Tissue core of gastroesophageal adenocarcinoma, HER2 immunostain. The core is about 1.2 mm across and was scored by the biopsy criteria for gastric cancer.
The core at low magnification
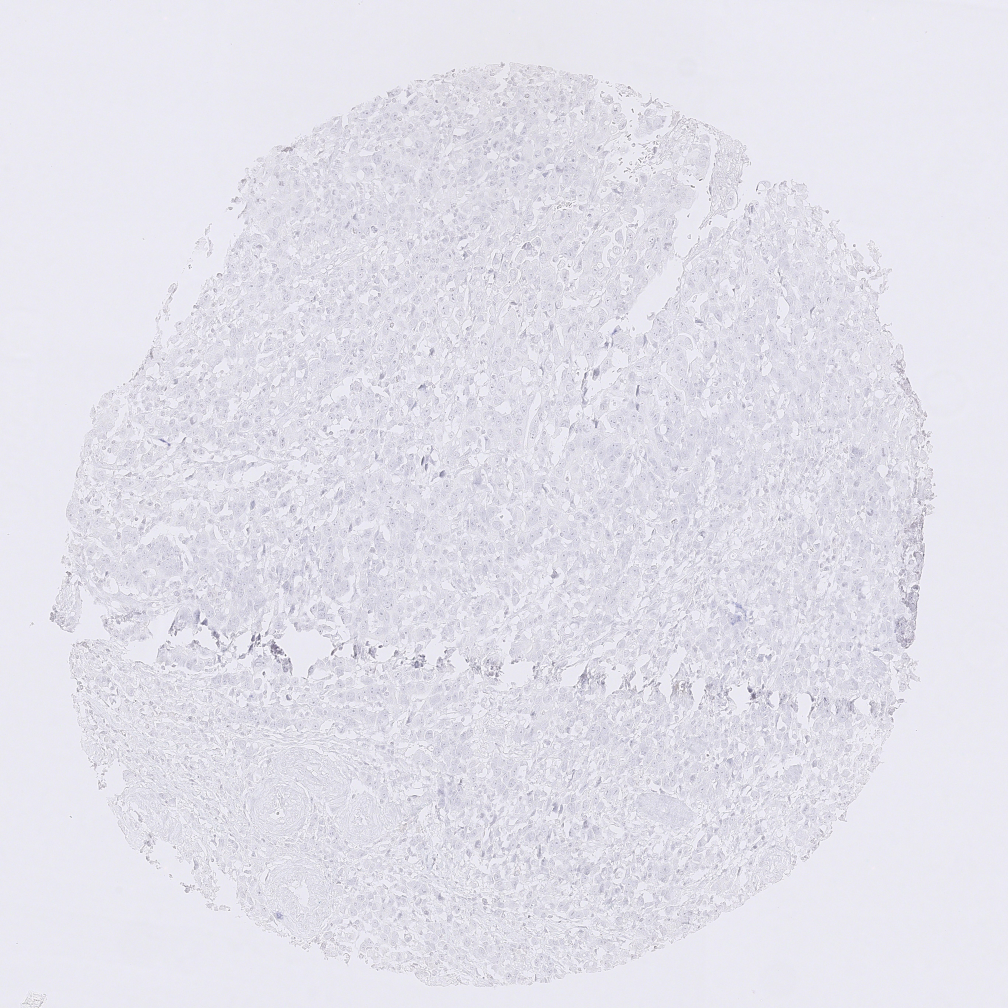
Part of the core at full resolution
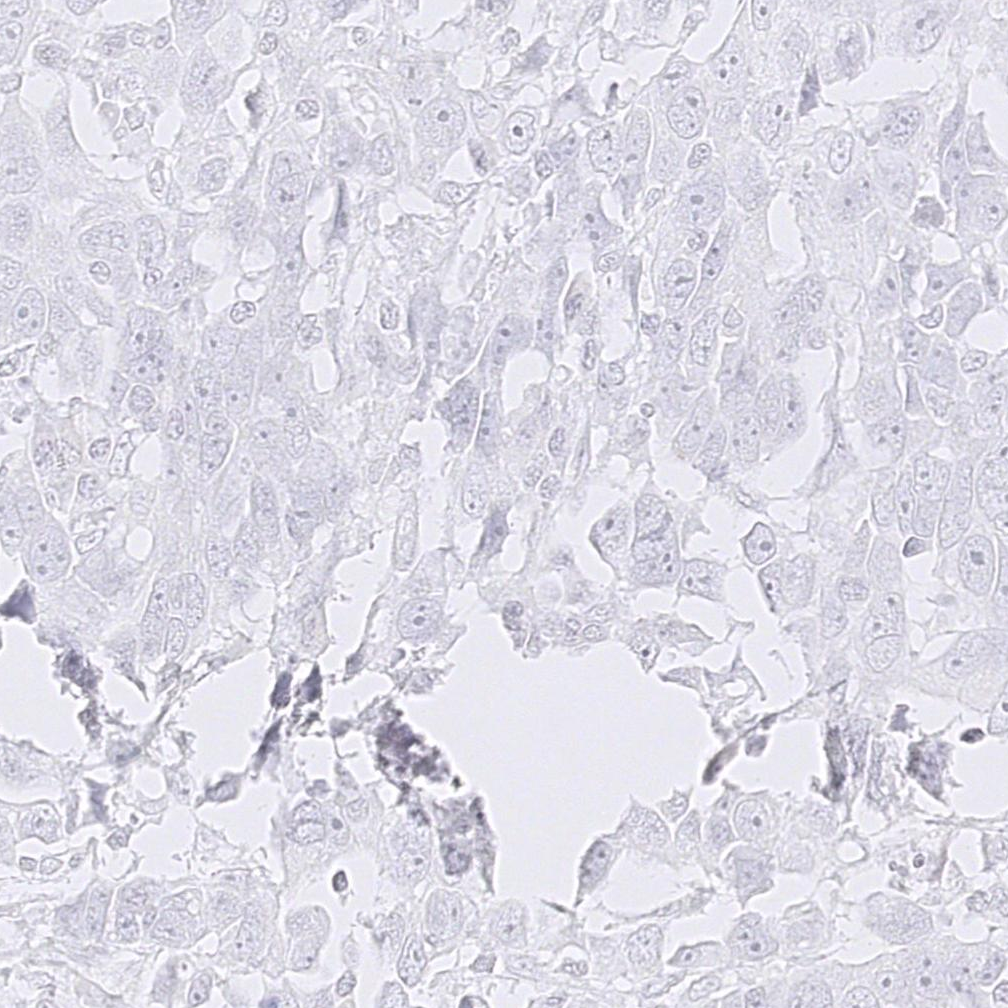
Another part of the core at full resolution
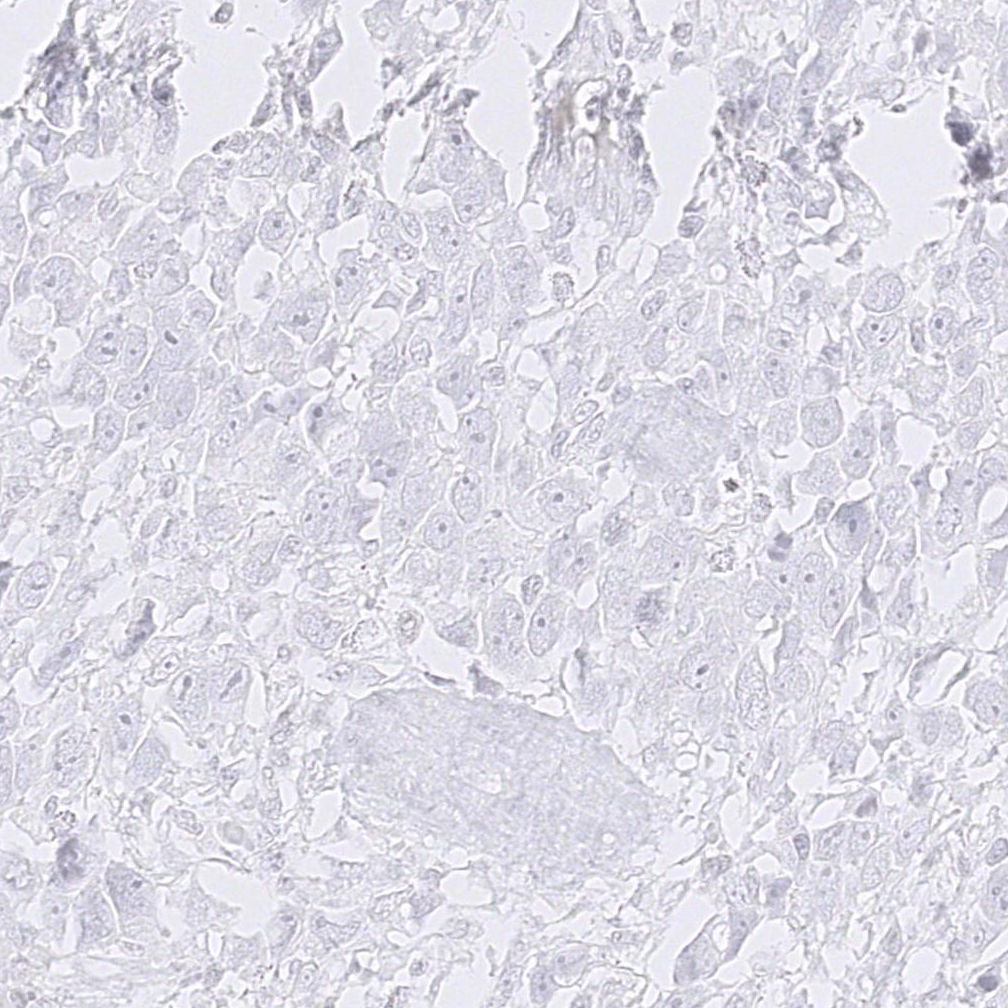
HER2 IHC score: 0
Interpretation: negative